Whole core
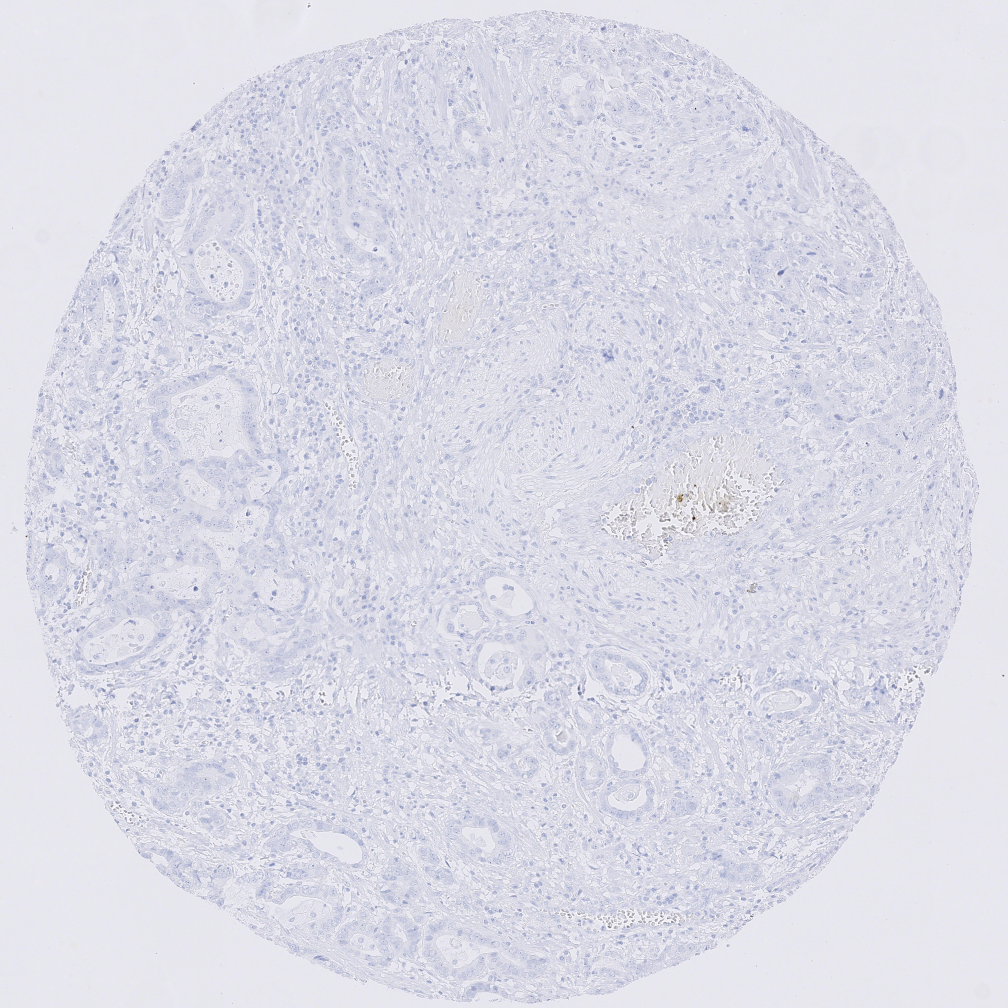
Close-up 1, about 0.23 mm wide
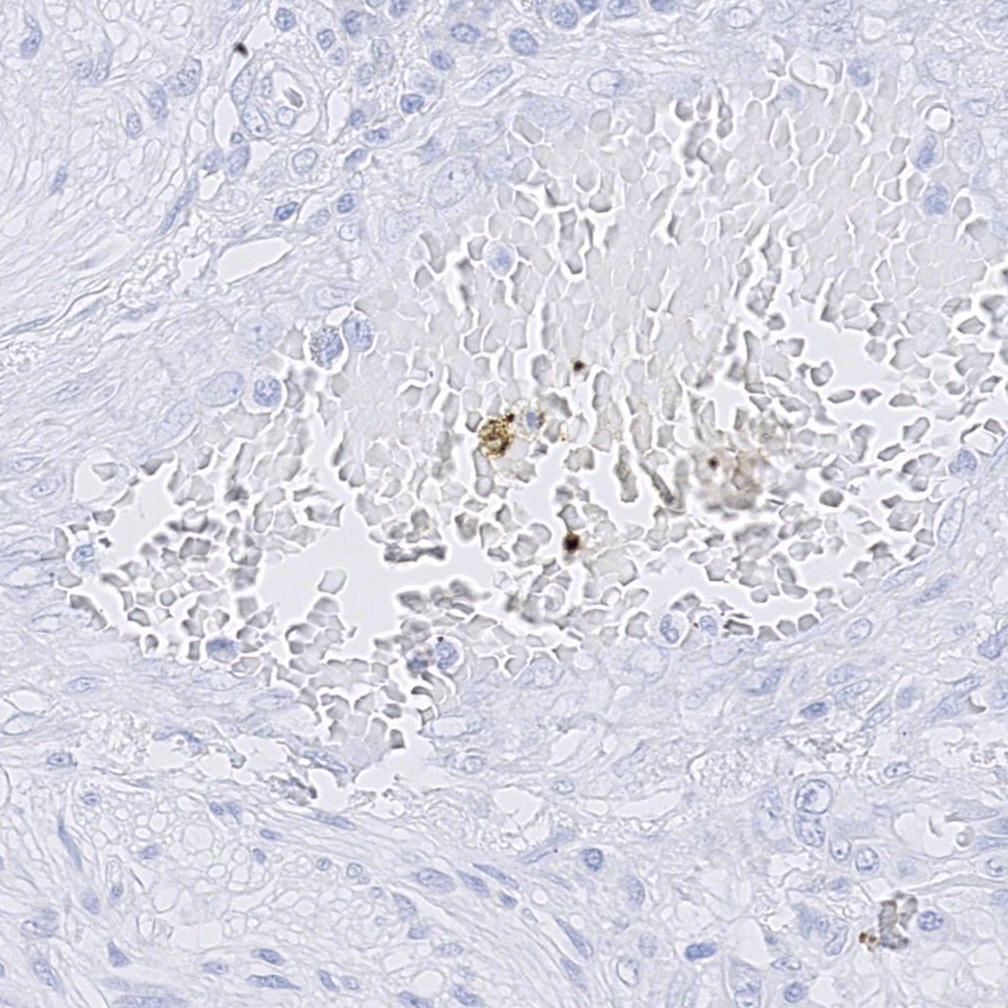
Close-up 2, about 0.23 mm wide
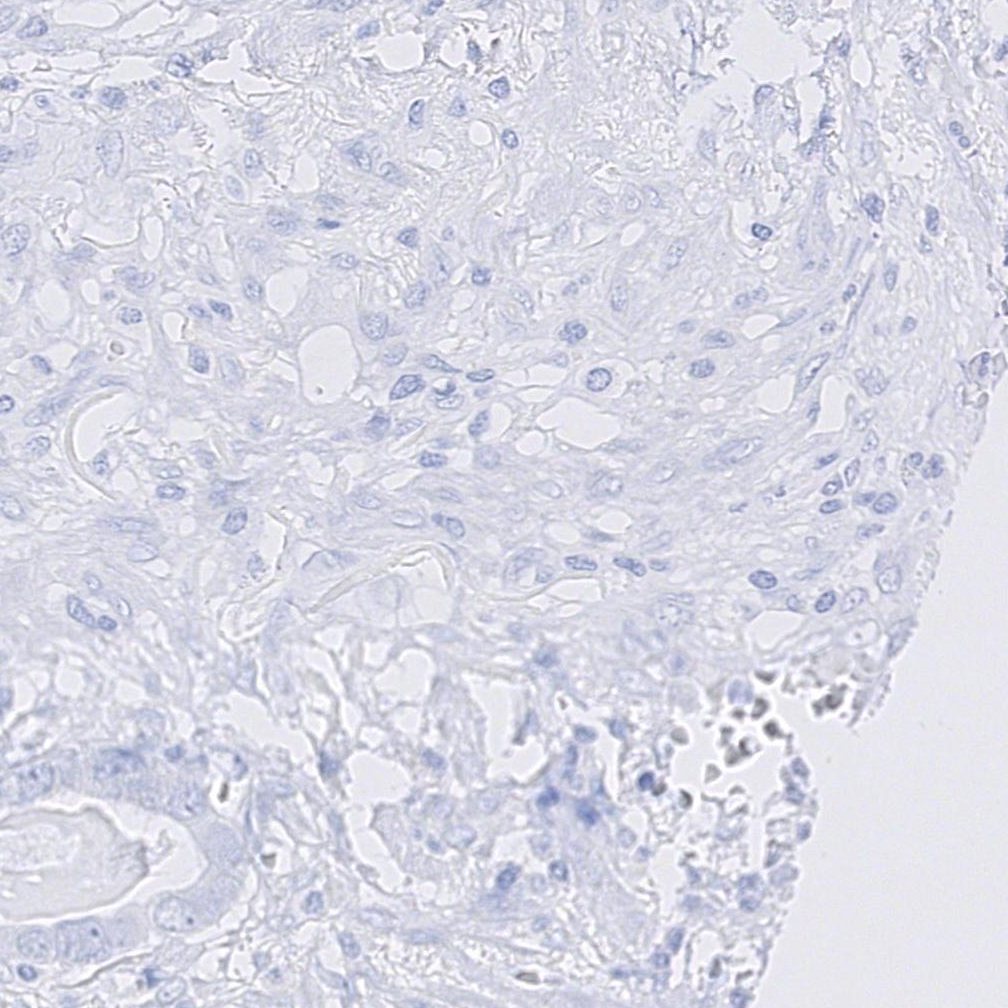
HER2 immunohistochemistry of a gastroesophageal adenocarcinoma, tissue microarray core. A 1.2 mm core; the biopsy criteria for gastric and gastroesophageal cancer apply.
HER2 IHC score: 0
Interpretation: negative